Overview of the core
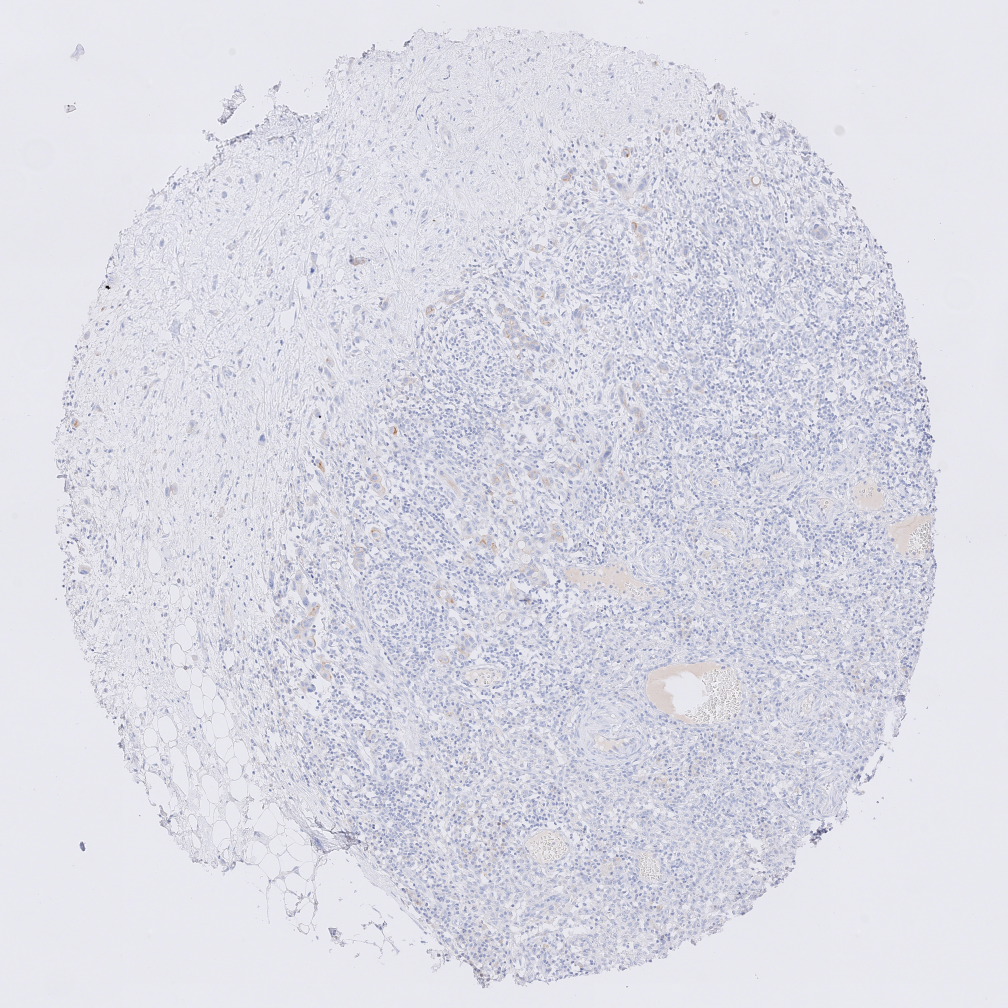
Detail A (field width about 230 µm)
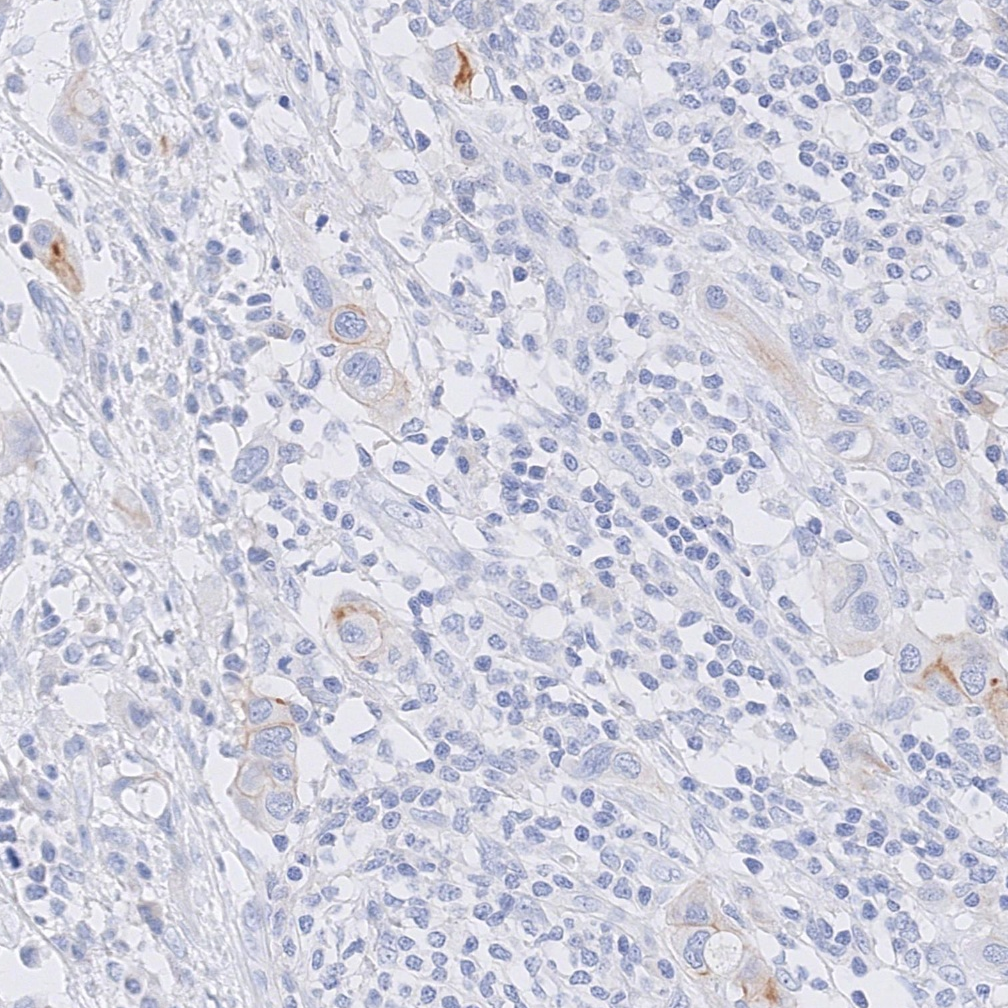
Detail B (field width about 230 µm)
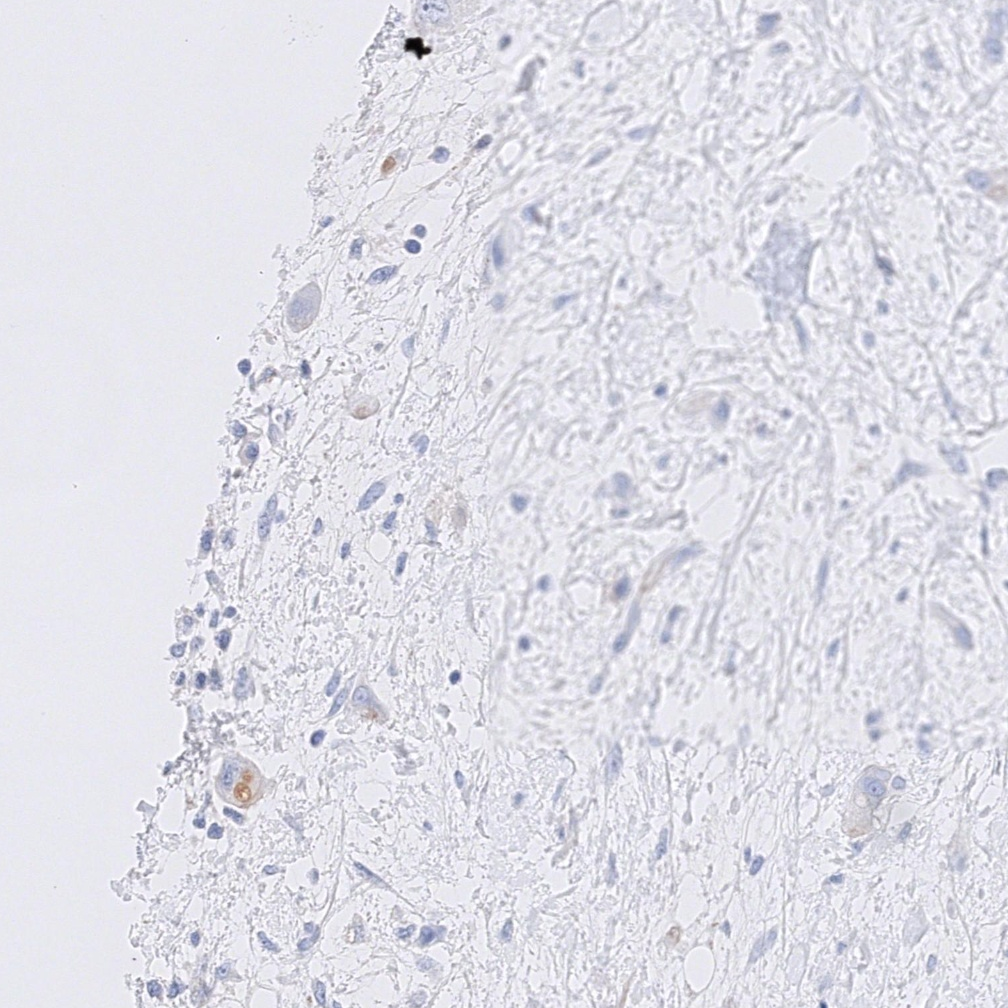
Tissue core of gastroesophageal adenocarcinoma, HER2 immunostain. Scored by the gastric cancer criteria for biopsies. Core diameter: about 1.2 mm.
{"her2_status": "negative"}